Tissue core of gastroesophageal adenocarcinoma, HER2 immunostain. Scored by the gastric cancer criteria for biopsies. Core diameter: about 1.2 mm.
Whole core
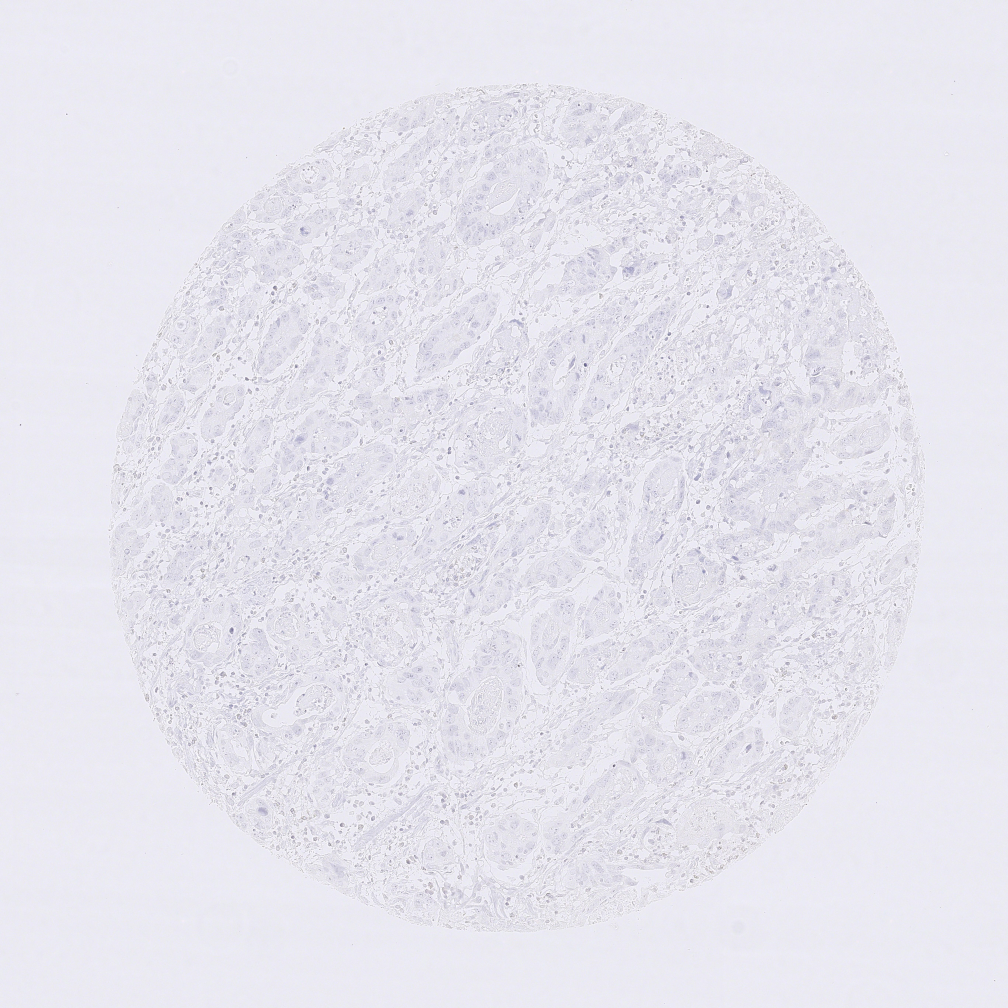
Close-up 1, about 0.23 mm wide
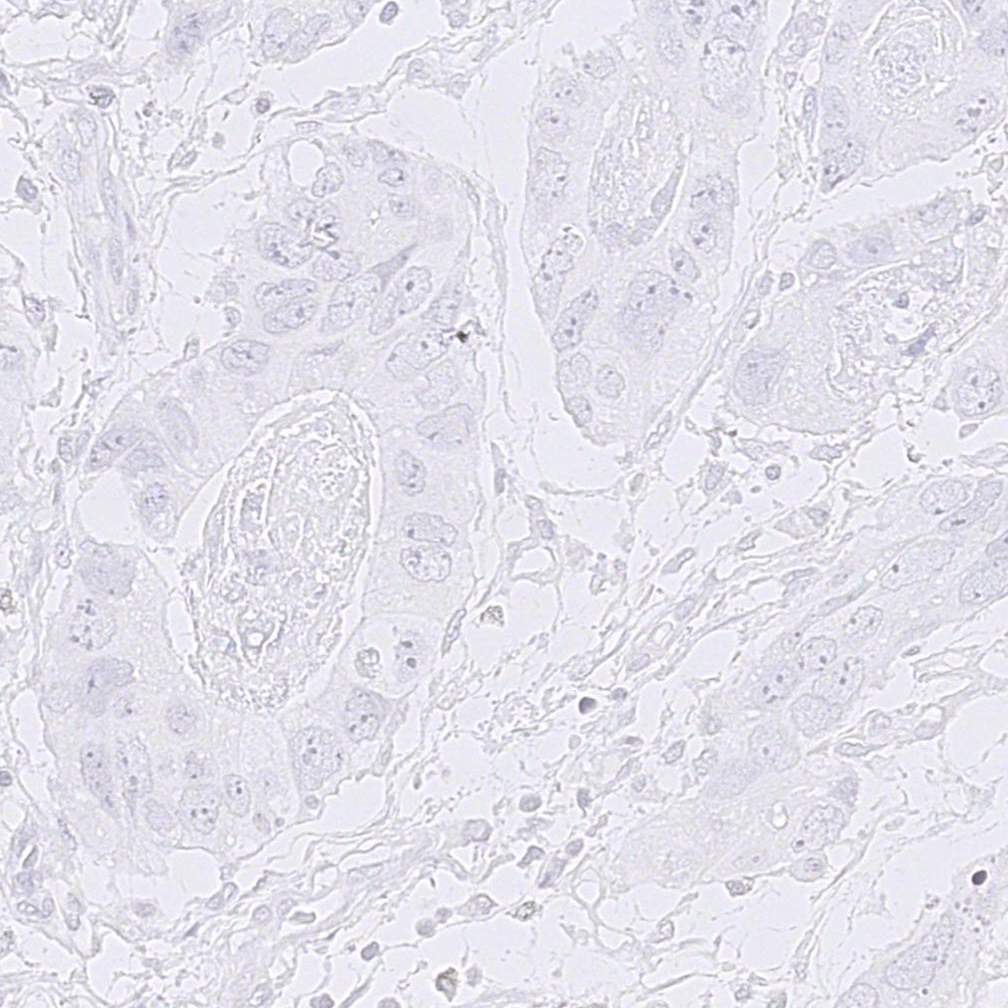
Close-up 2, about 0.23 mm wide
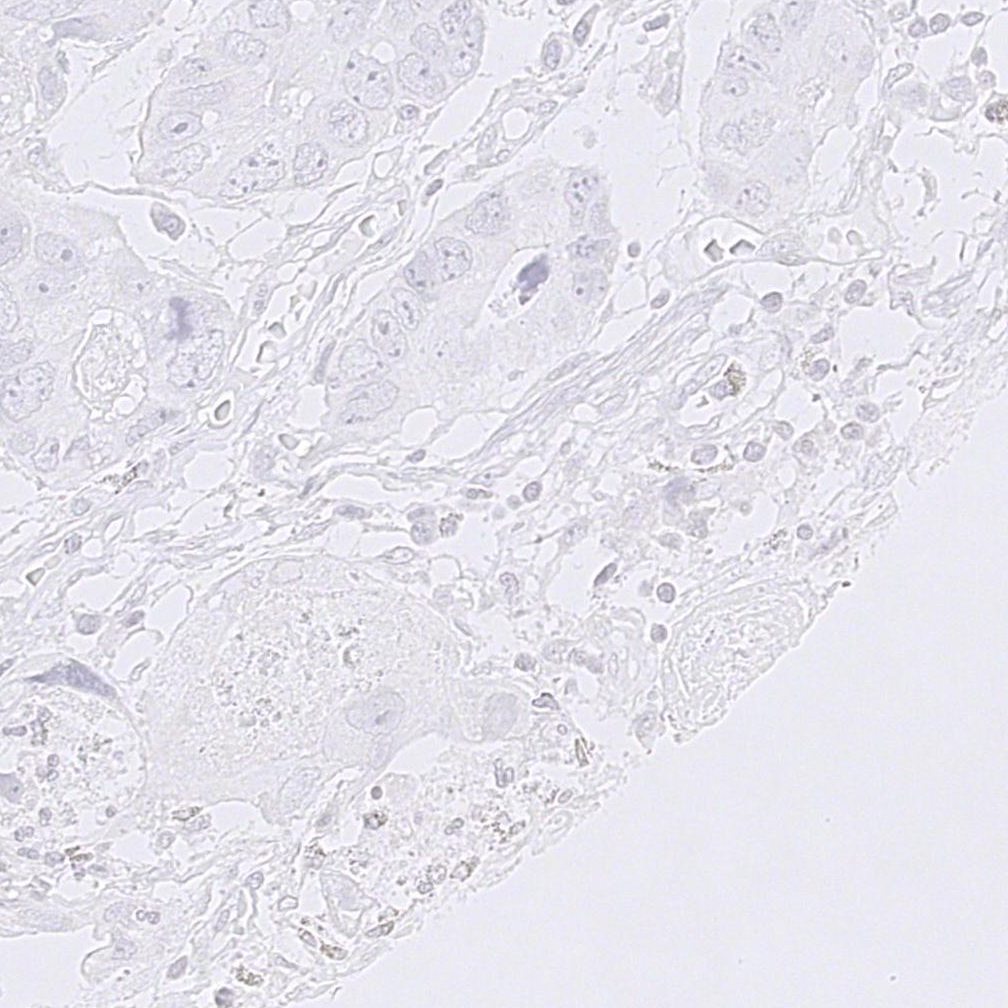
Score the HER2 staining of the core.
IHC score: 0, negative. This score means no membrane staining, or staining in fewer than 5 tumor cells.